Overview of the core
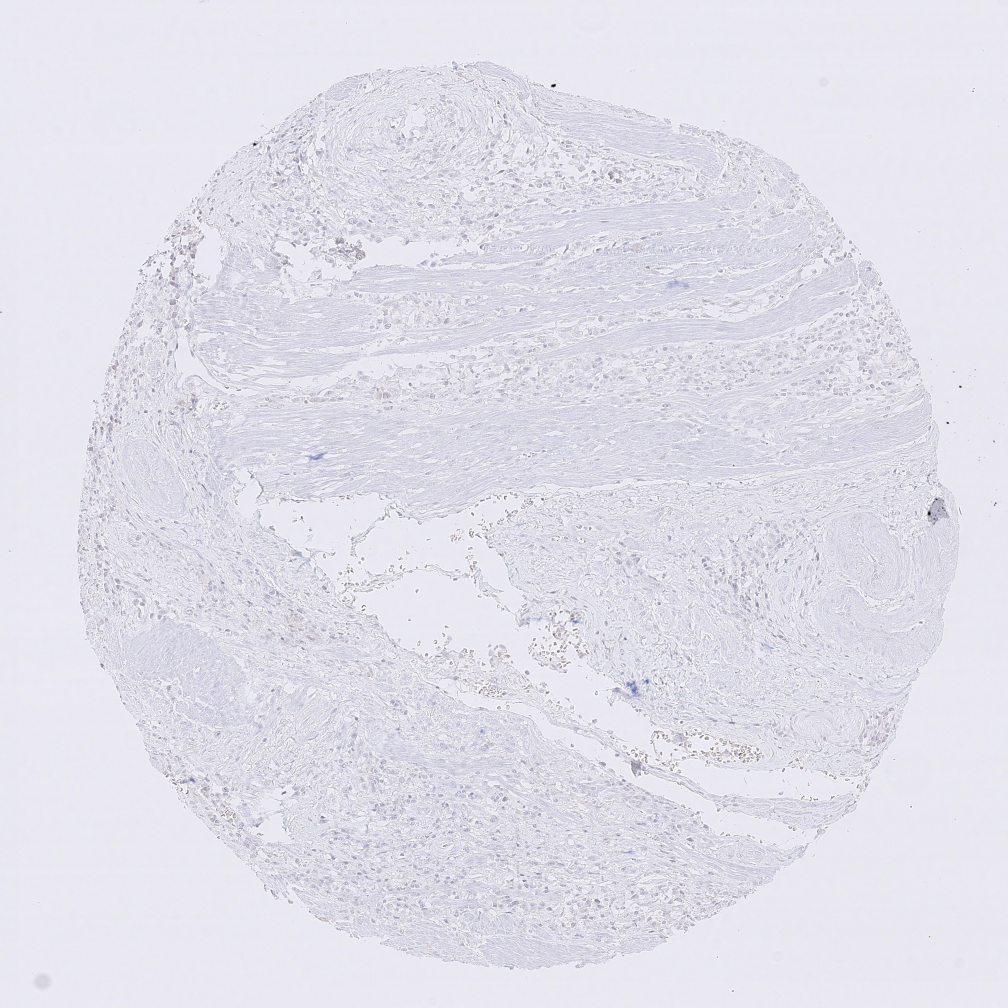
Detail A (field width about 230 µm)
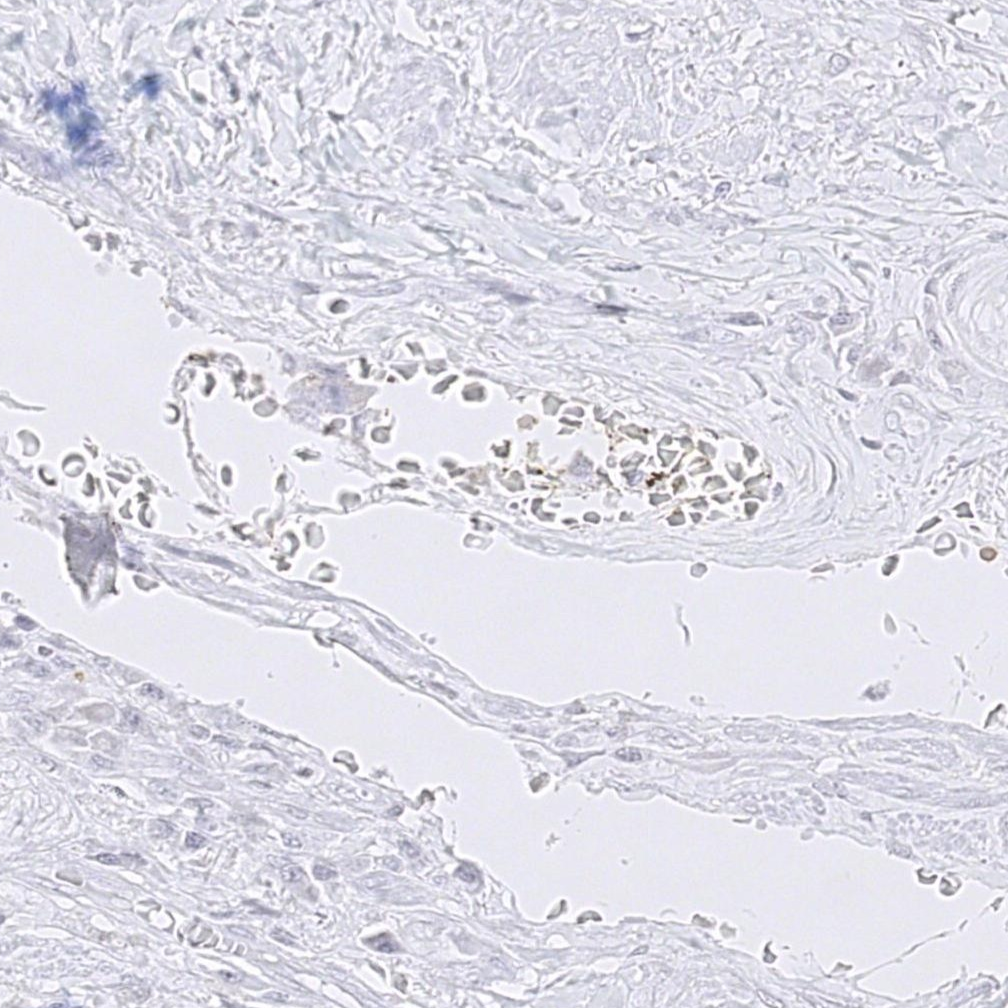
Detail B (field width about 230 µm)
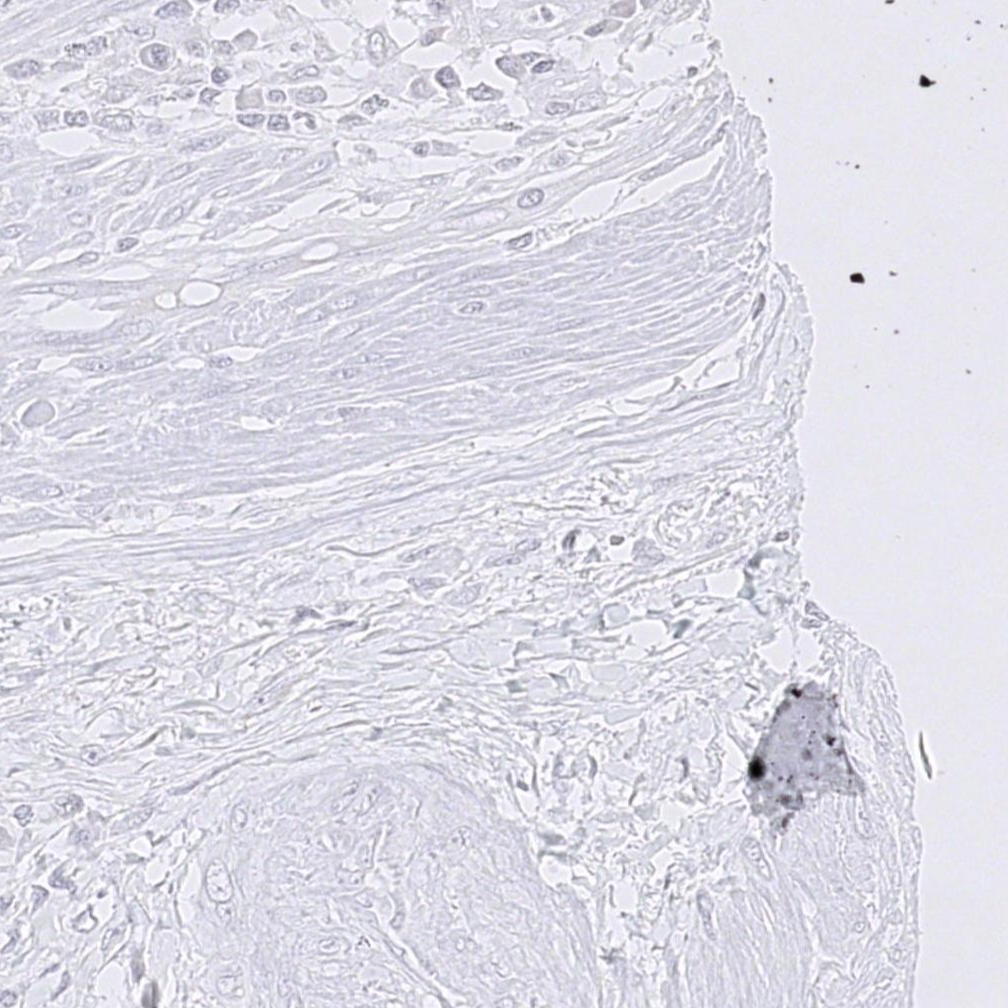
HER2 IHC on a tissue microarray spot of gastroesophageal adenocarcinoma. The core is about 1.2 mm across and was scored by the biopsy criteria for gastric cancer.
{"her2_score": "0", "interpretation": "negative"}